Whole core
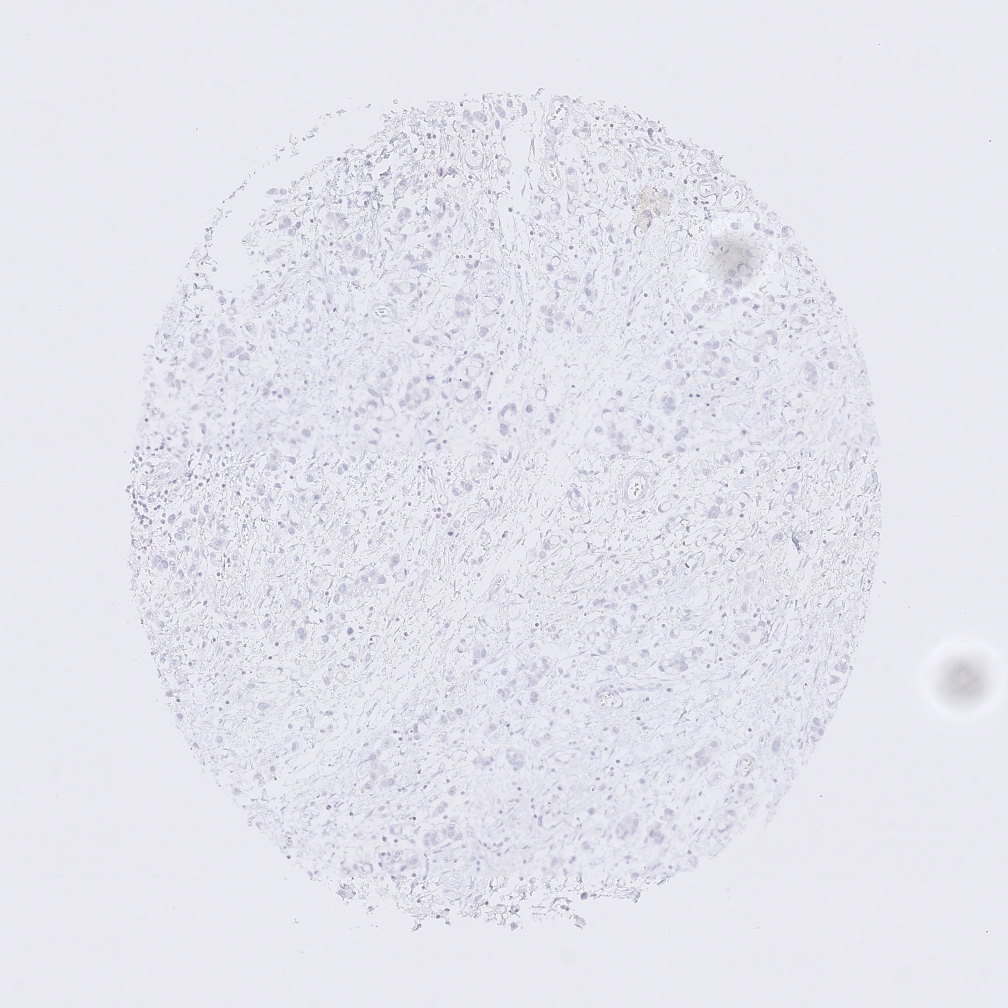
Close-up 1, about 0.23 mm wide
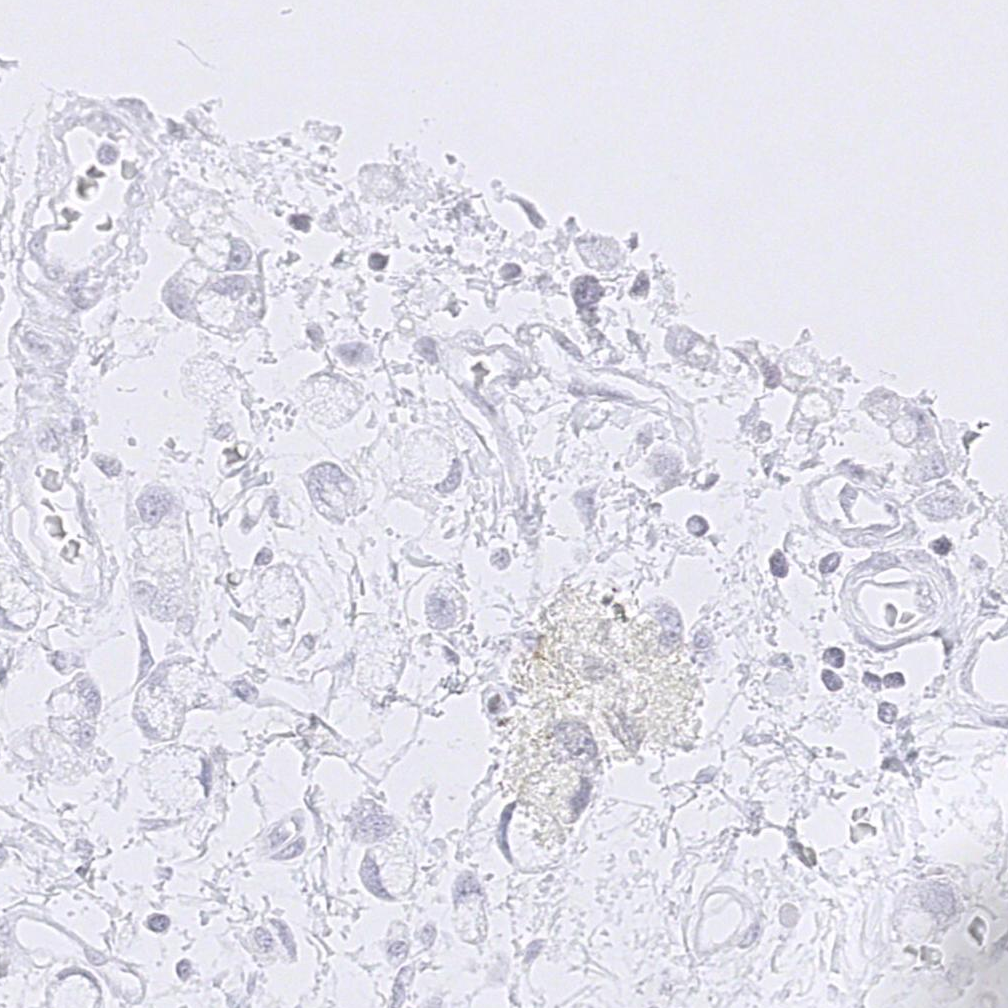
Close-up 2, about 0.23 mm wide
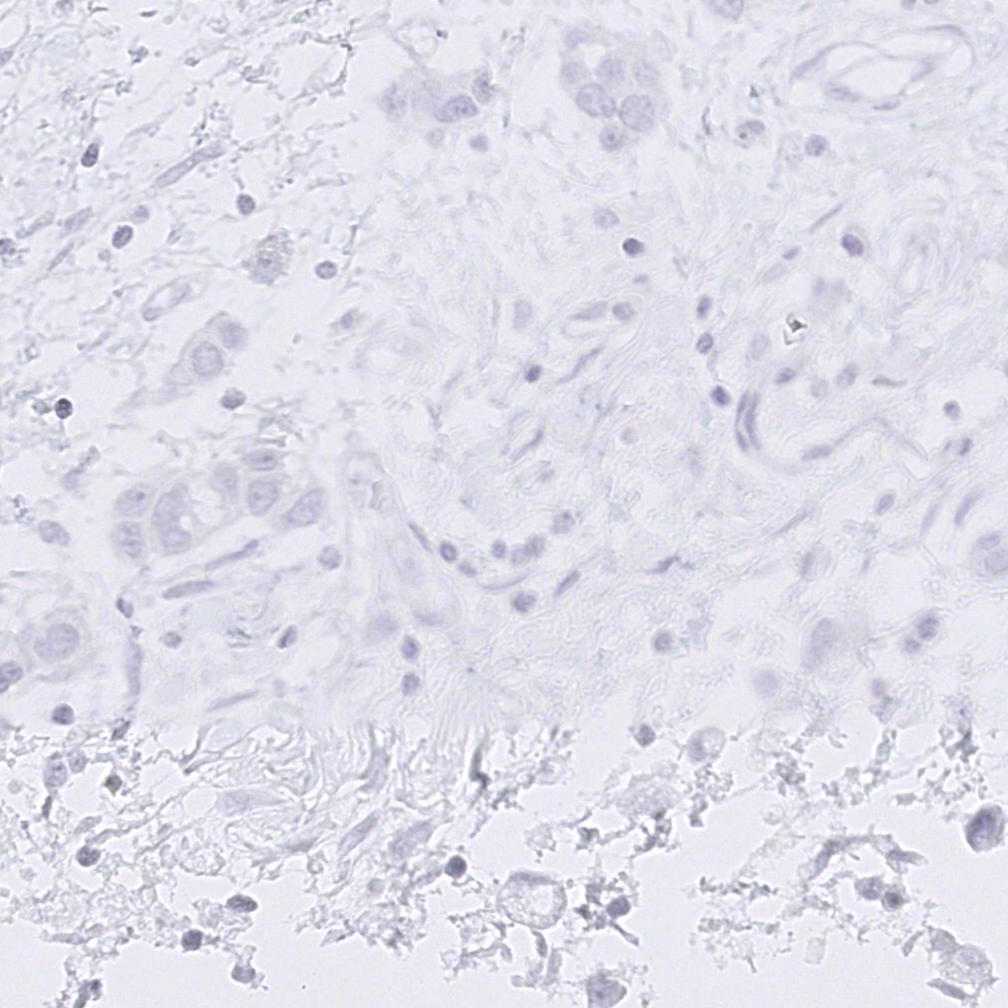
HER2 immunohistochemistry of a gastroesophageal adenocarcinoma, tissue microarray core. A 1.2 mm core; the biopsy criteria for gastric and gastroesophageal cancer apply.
HER2 score: 0 (negative).